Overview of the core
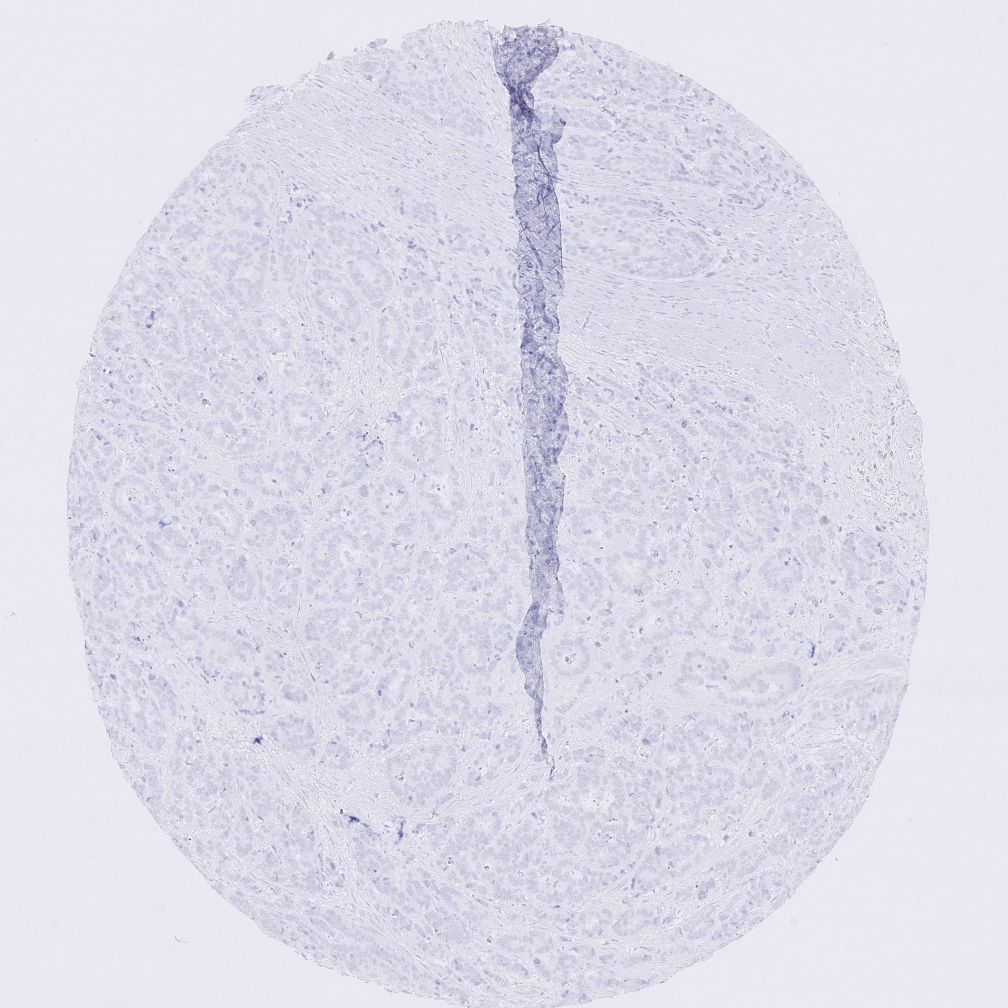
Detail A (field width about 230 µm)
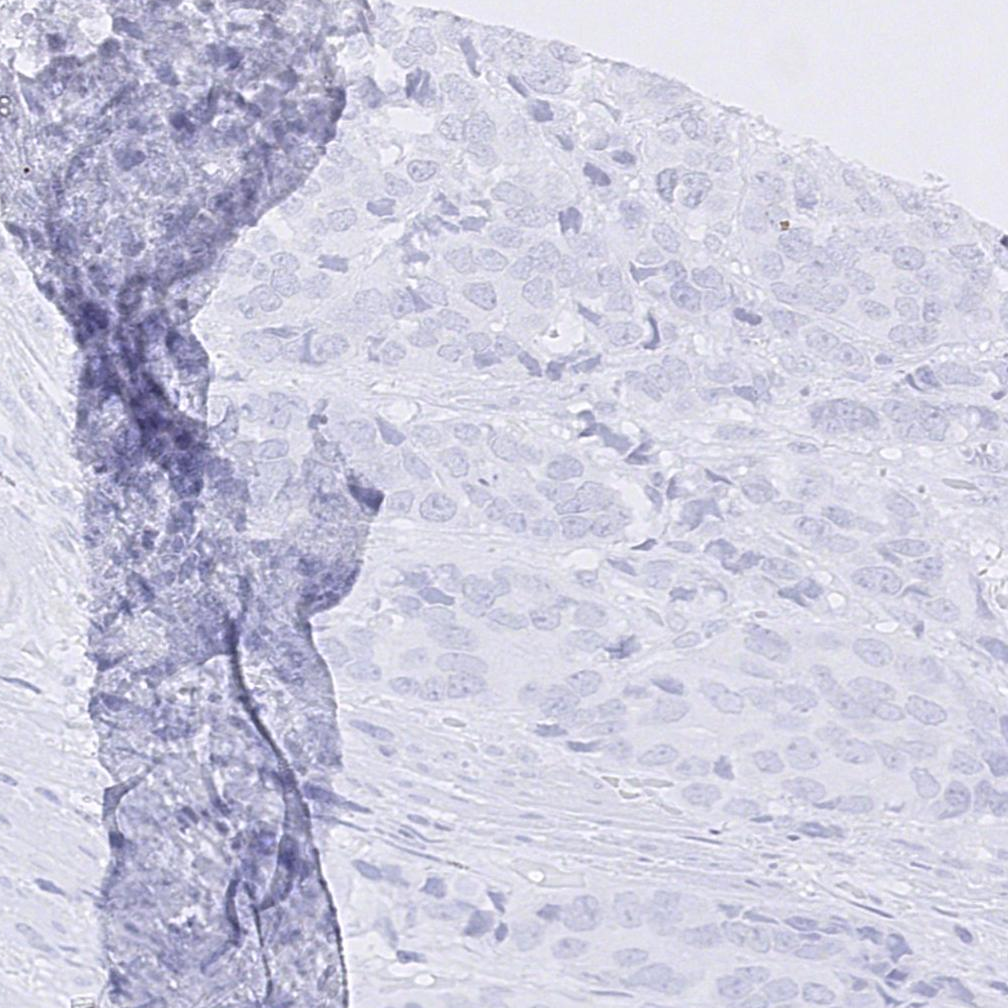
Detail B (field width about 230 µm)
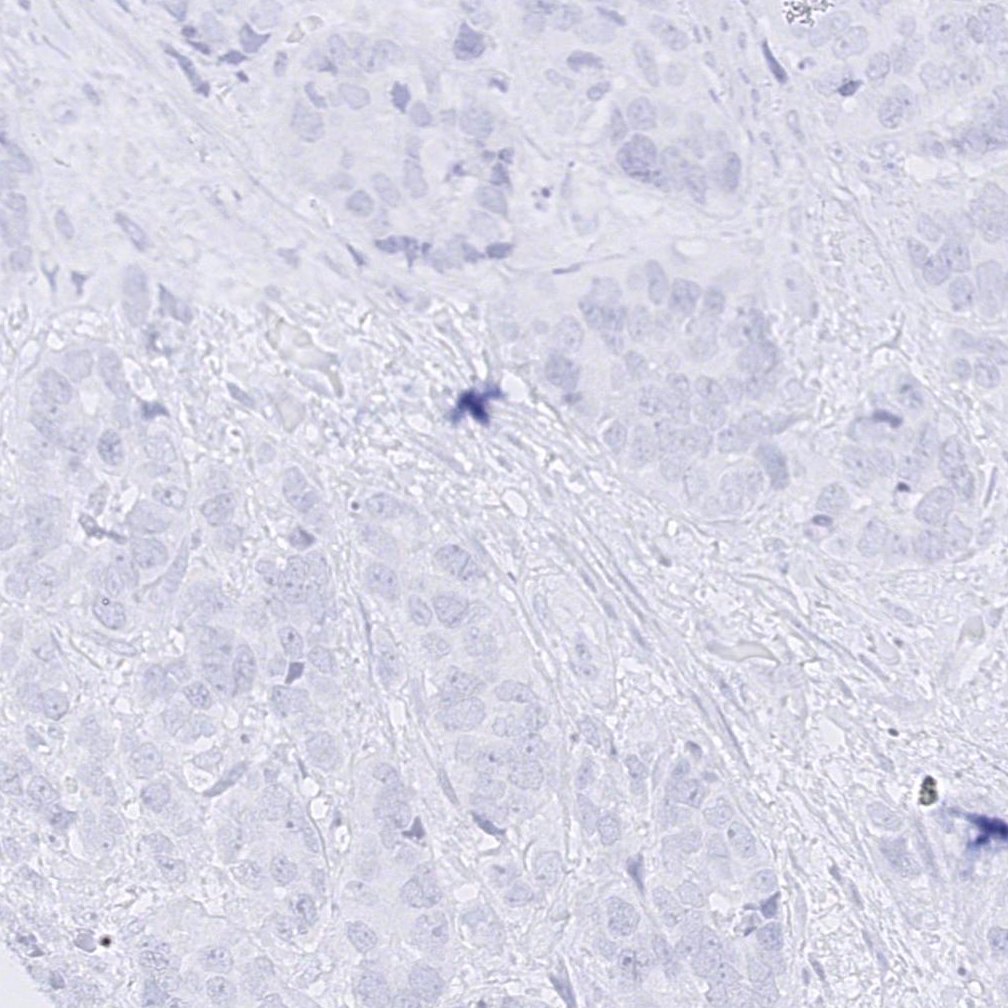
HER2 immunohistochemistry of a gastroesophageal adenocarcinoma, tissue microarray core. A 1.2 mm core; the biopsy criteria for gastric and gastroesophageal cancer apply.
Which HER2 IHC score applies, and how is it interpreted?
HER2 score: 0, negative. This score means no group of 5 or more tumor cells with membrane staining.